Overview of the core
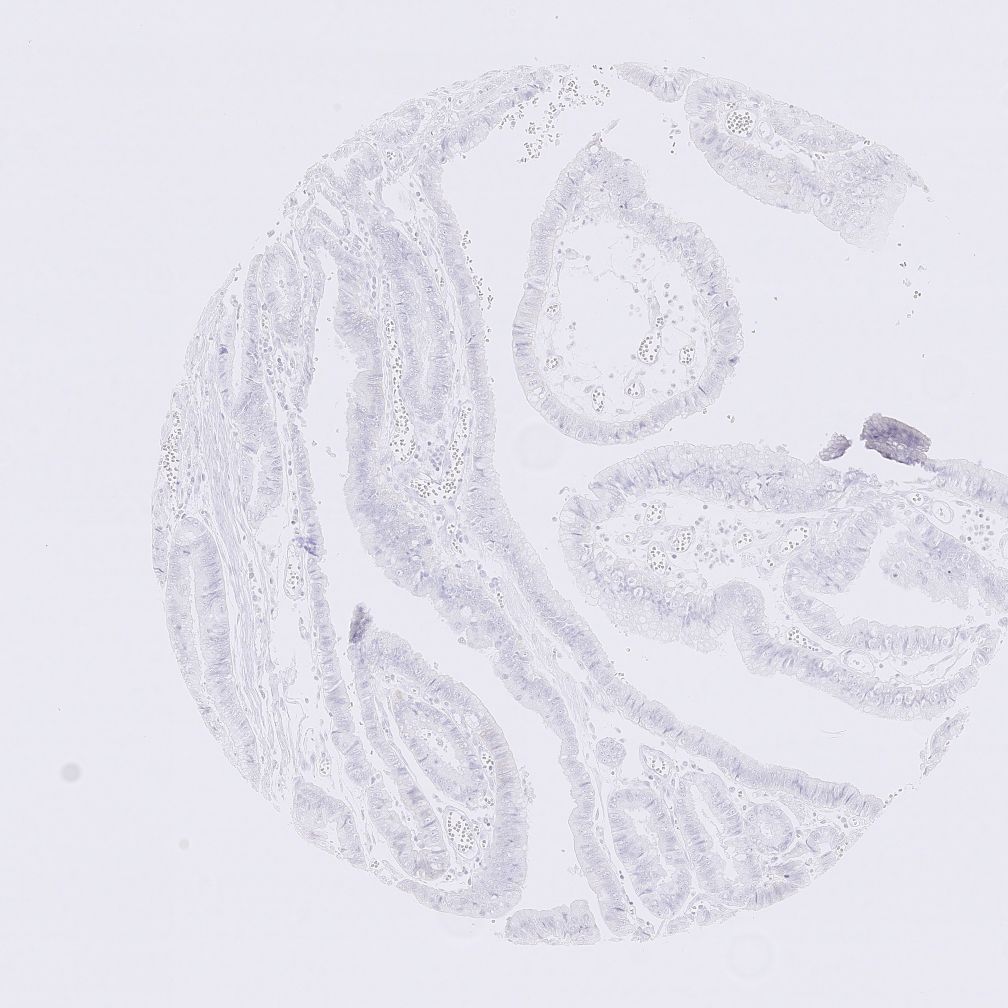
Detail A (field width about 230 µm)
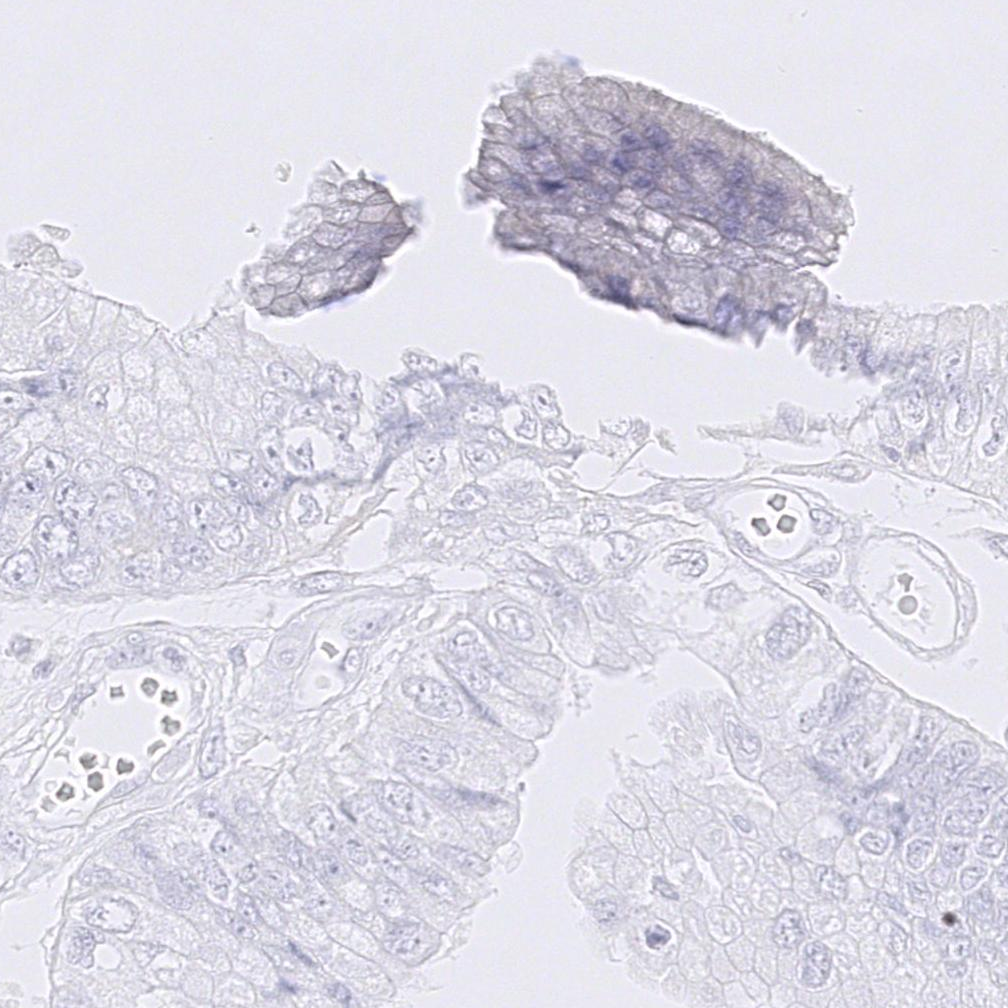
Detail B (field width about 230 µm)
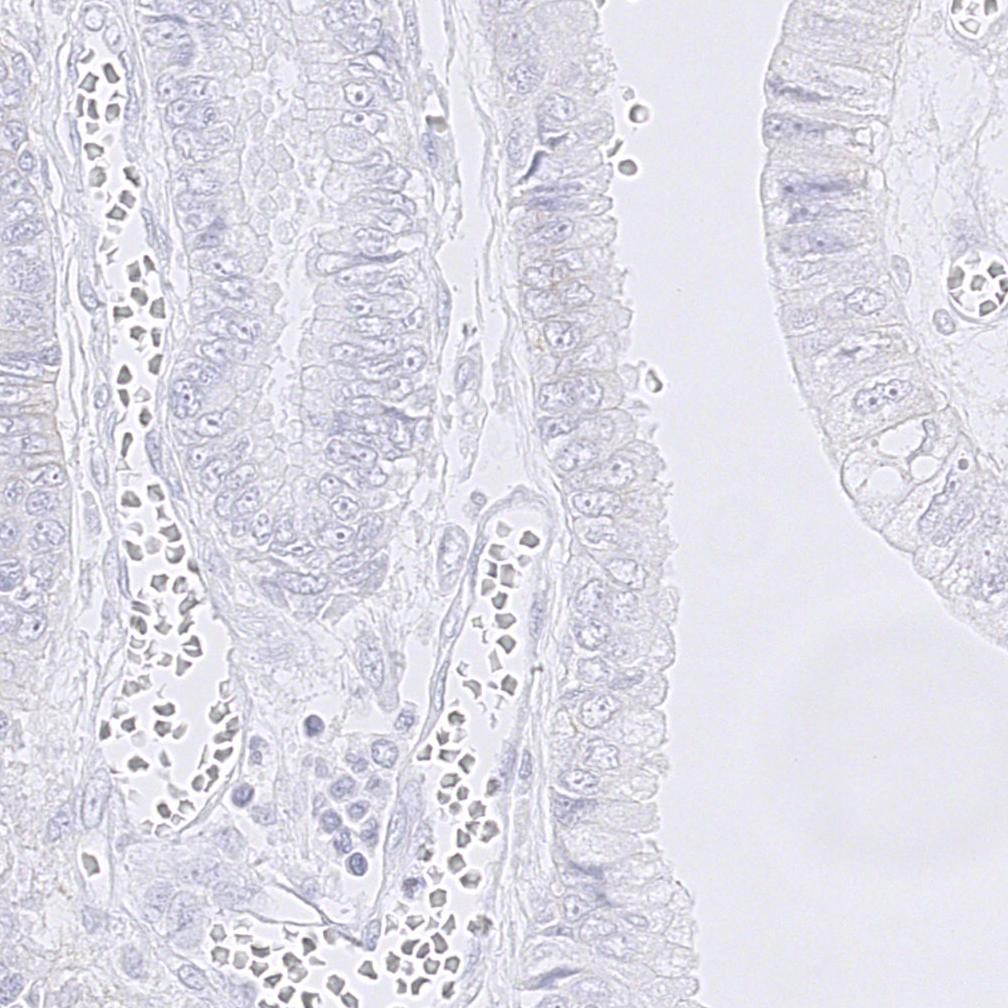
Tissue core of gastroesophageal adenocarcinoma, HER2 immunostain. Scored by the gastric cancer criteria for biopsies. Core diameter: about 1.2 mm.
{"her2_ihc_score": "0", "interpretation": "negative"}